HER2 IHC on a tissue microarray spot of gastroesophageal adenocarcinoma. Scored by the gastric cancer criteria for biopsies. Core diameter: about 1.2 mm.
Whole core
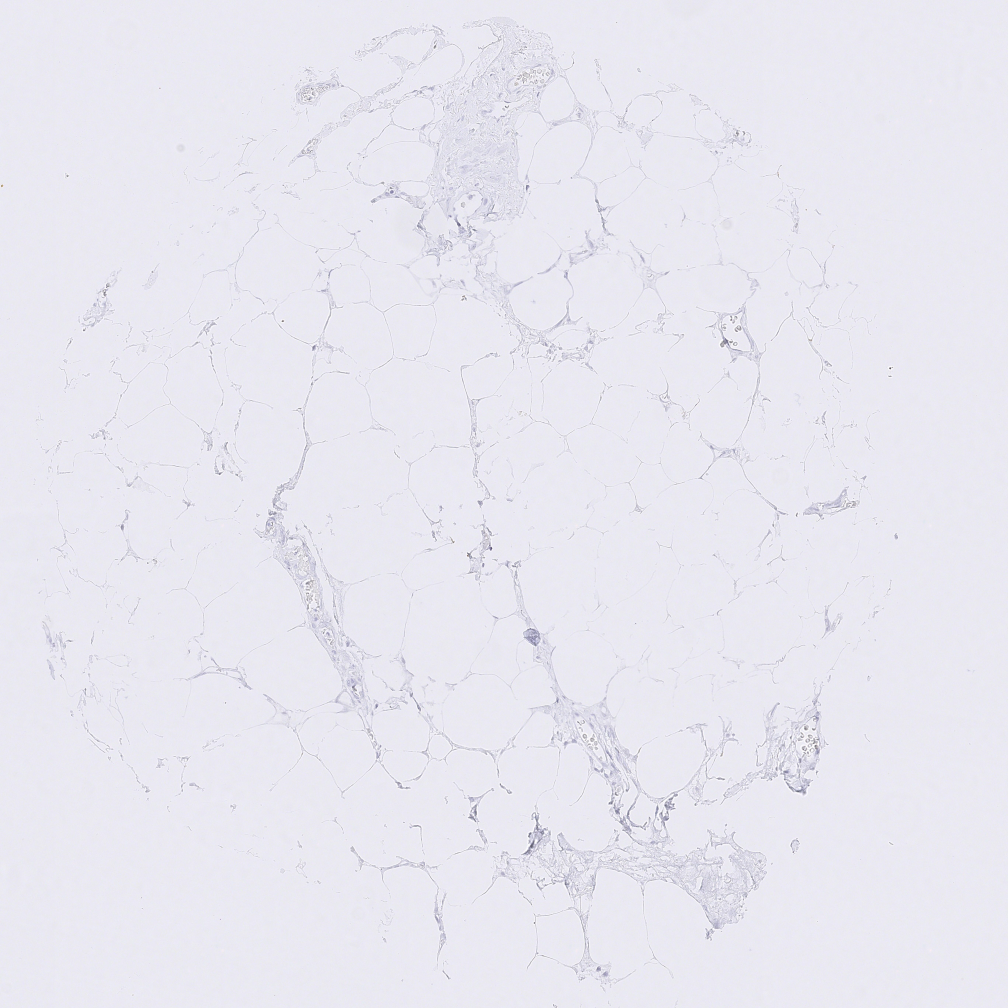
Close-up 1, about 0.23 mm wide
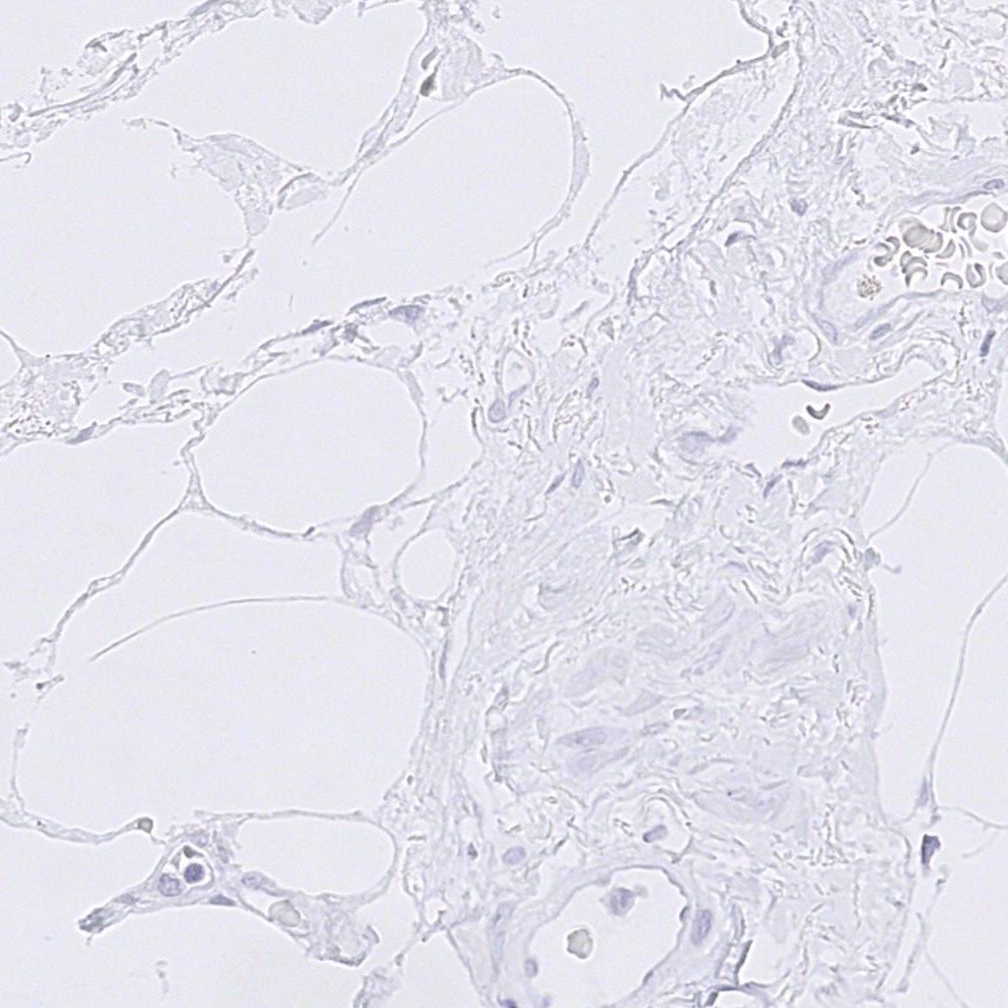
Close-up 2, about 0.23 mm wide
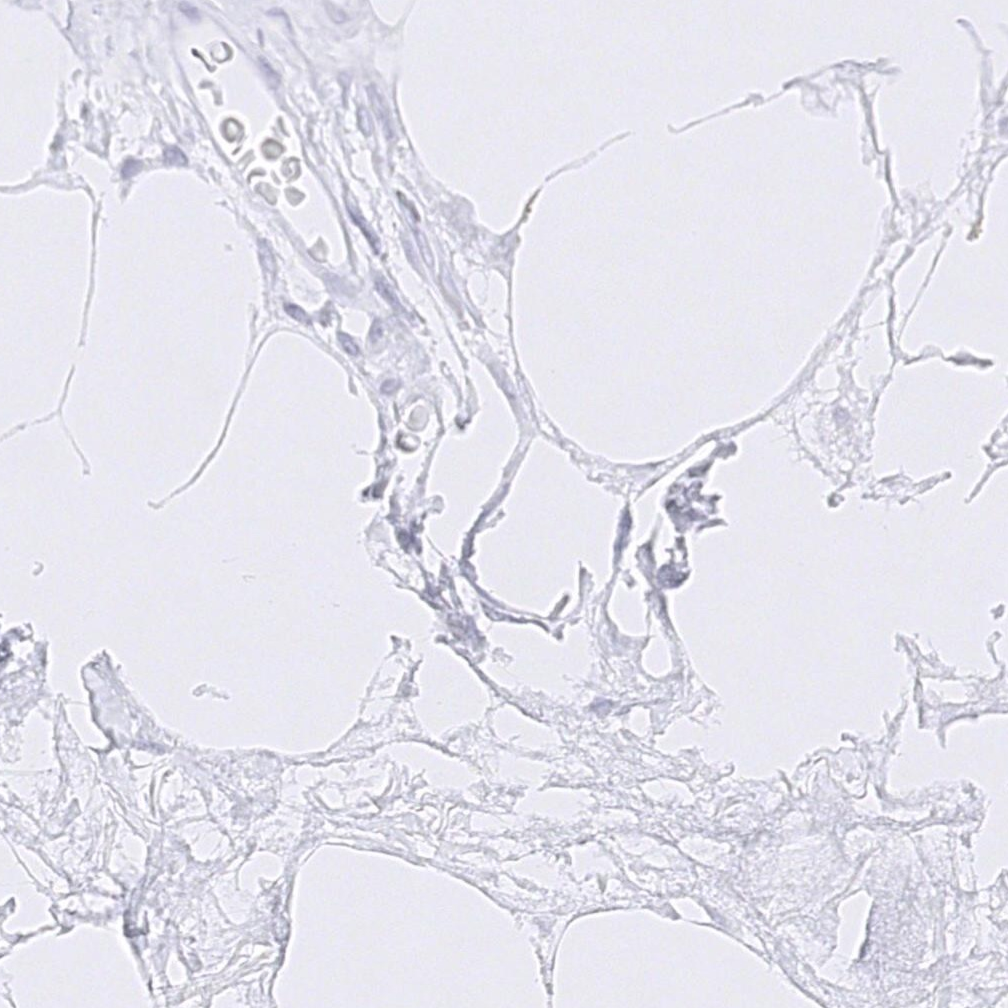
{"her2_score": "0", "interpretation": "negative"}